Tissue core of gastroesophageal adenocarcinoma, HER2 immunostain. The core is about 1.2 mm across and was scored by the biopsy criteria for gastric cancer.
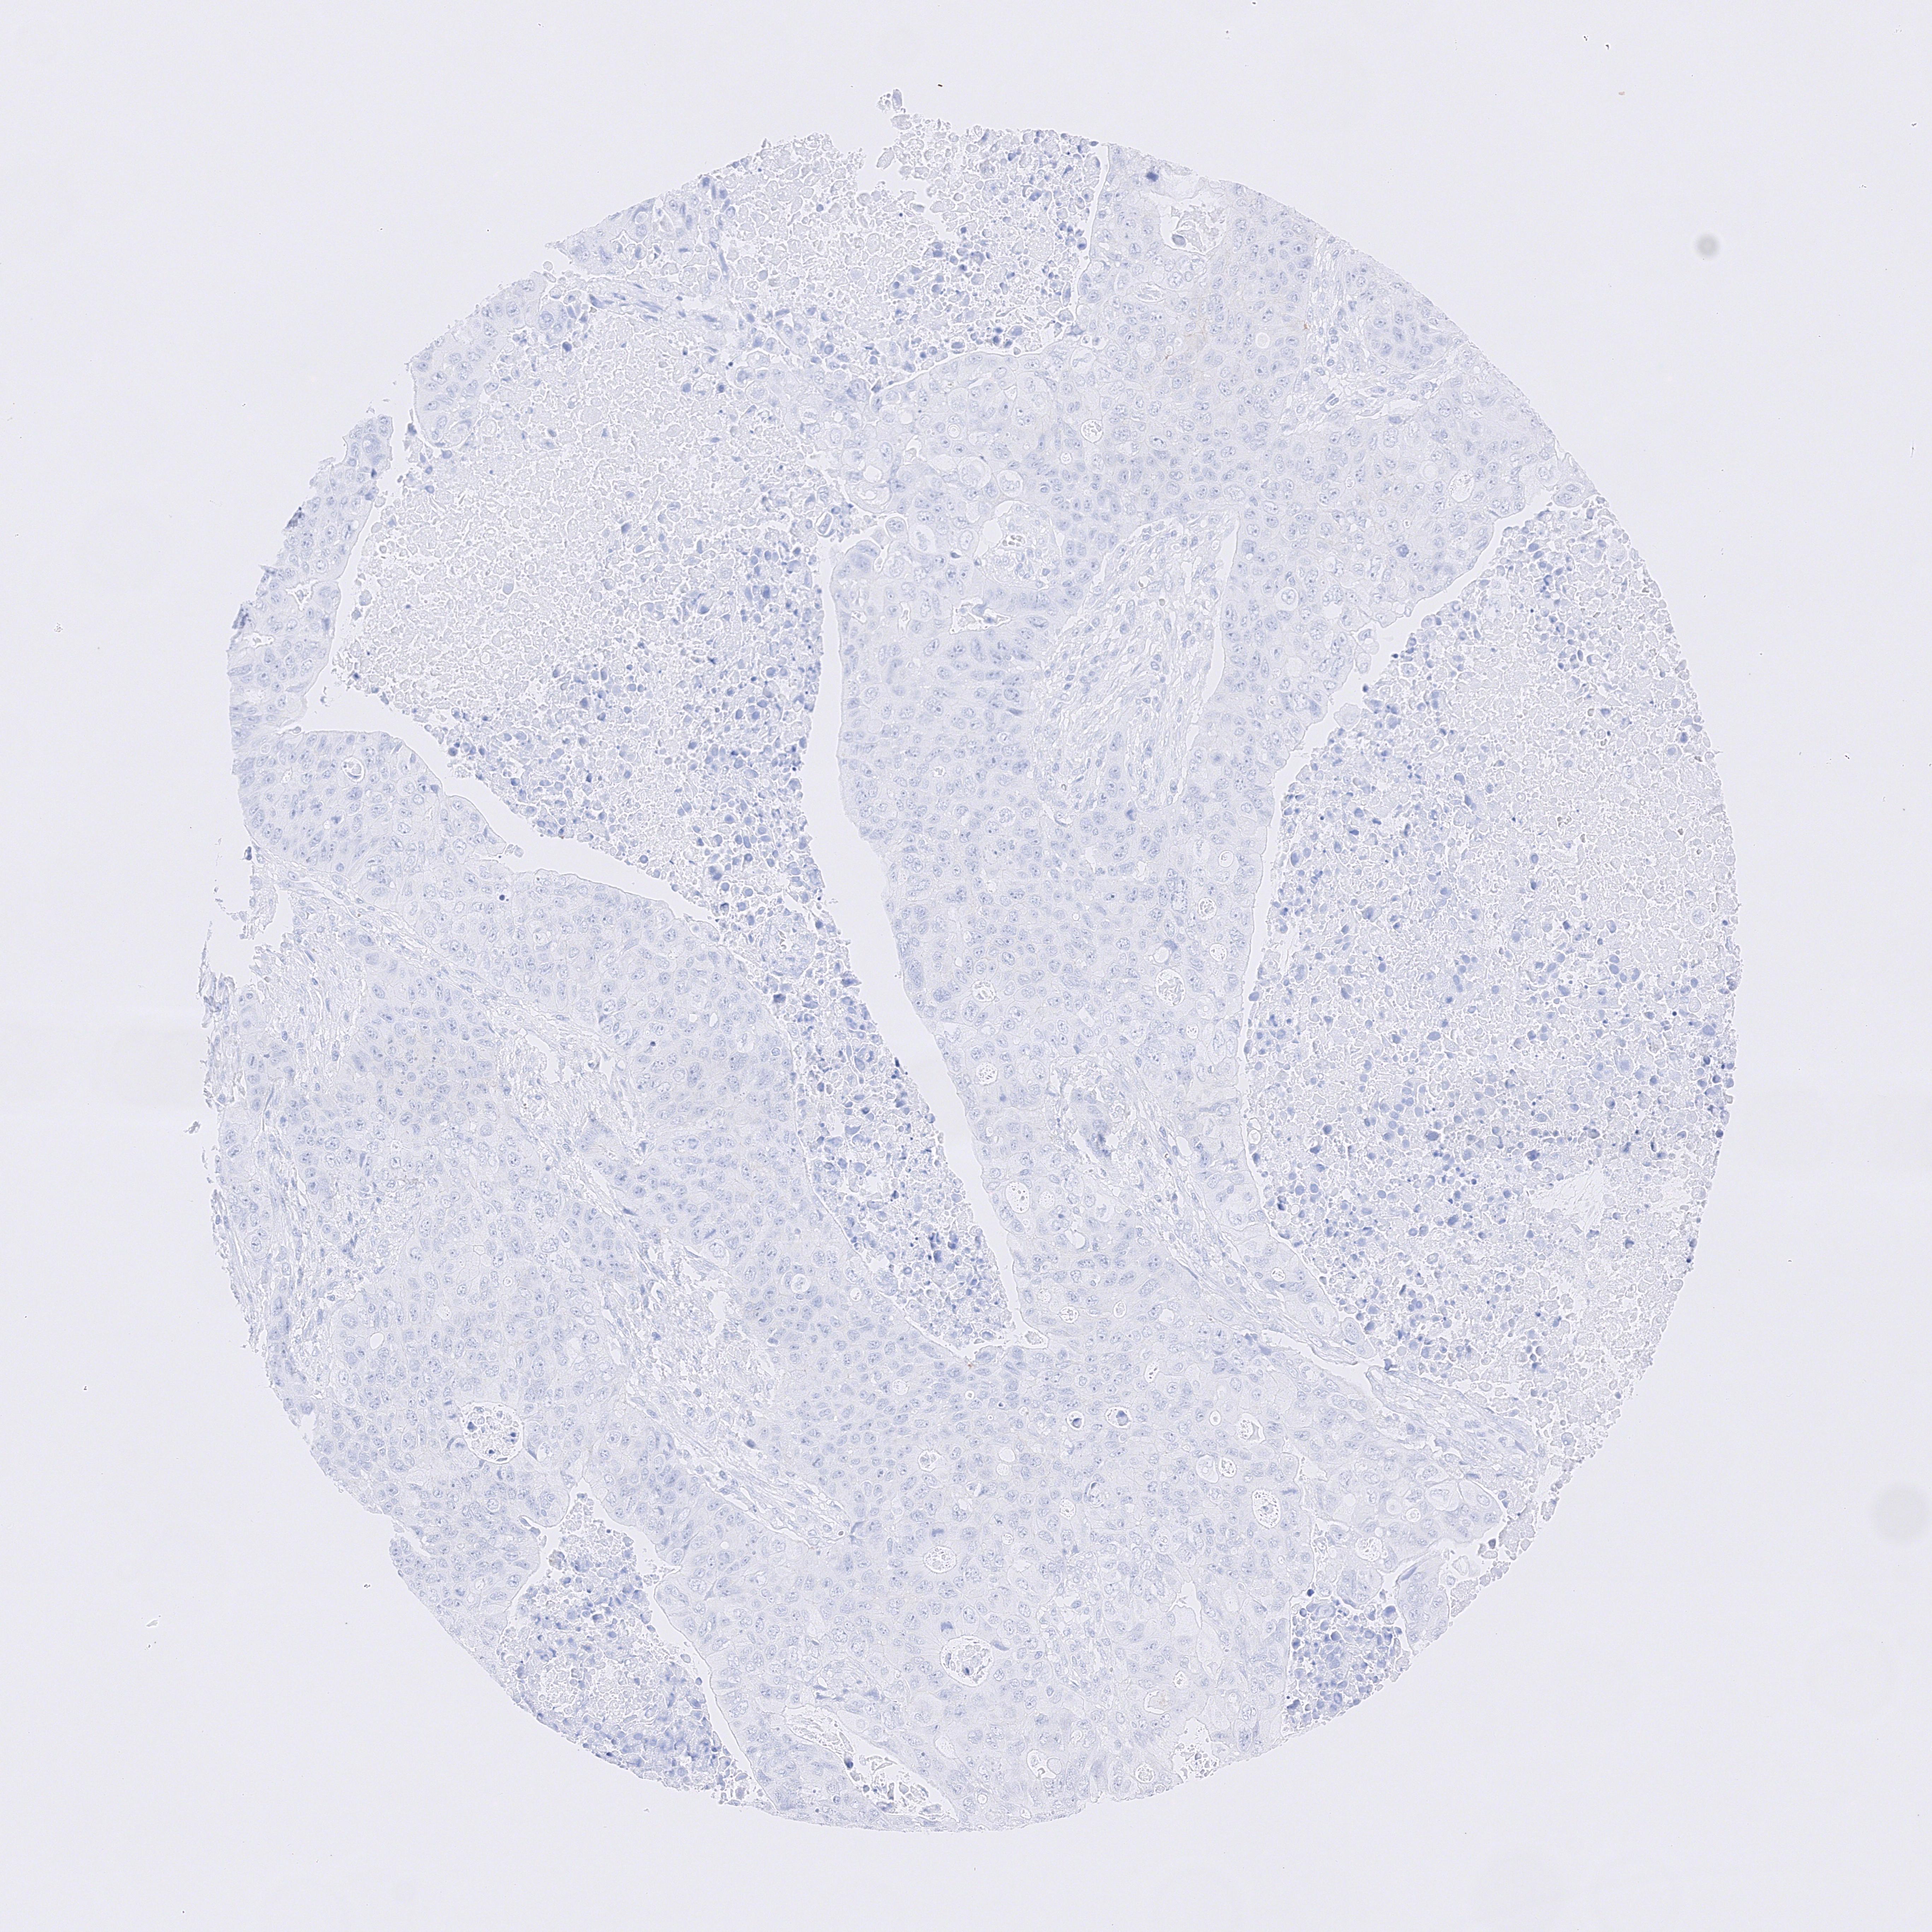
IHC score: 0 (negative).